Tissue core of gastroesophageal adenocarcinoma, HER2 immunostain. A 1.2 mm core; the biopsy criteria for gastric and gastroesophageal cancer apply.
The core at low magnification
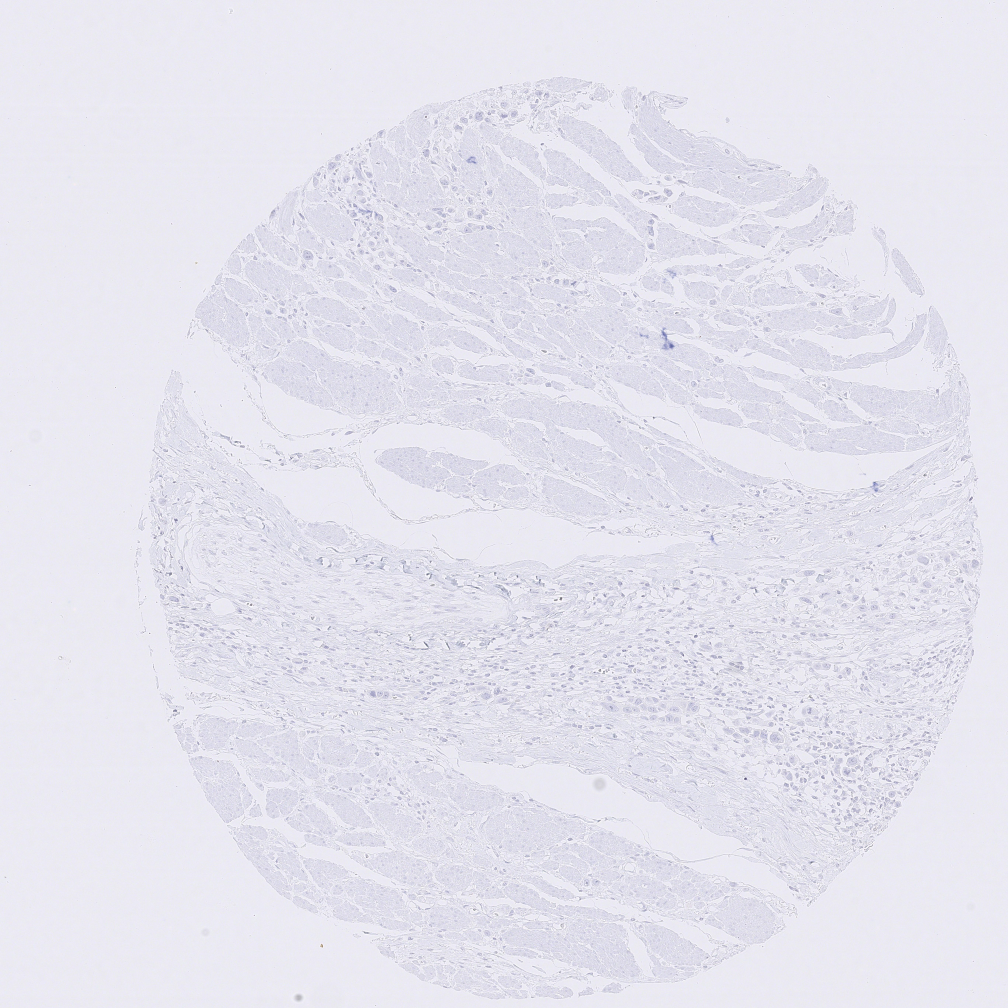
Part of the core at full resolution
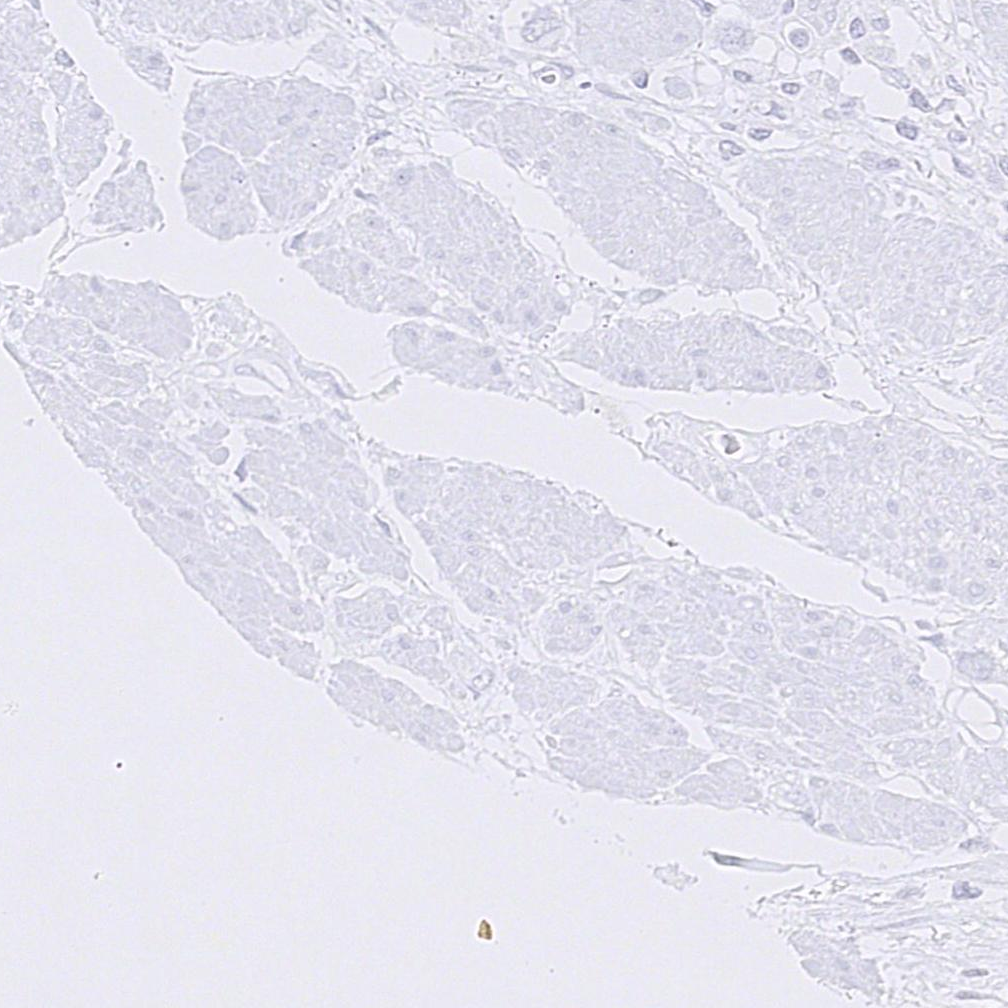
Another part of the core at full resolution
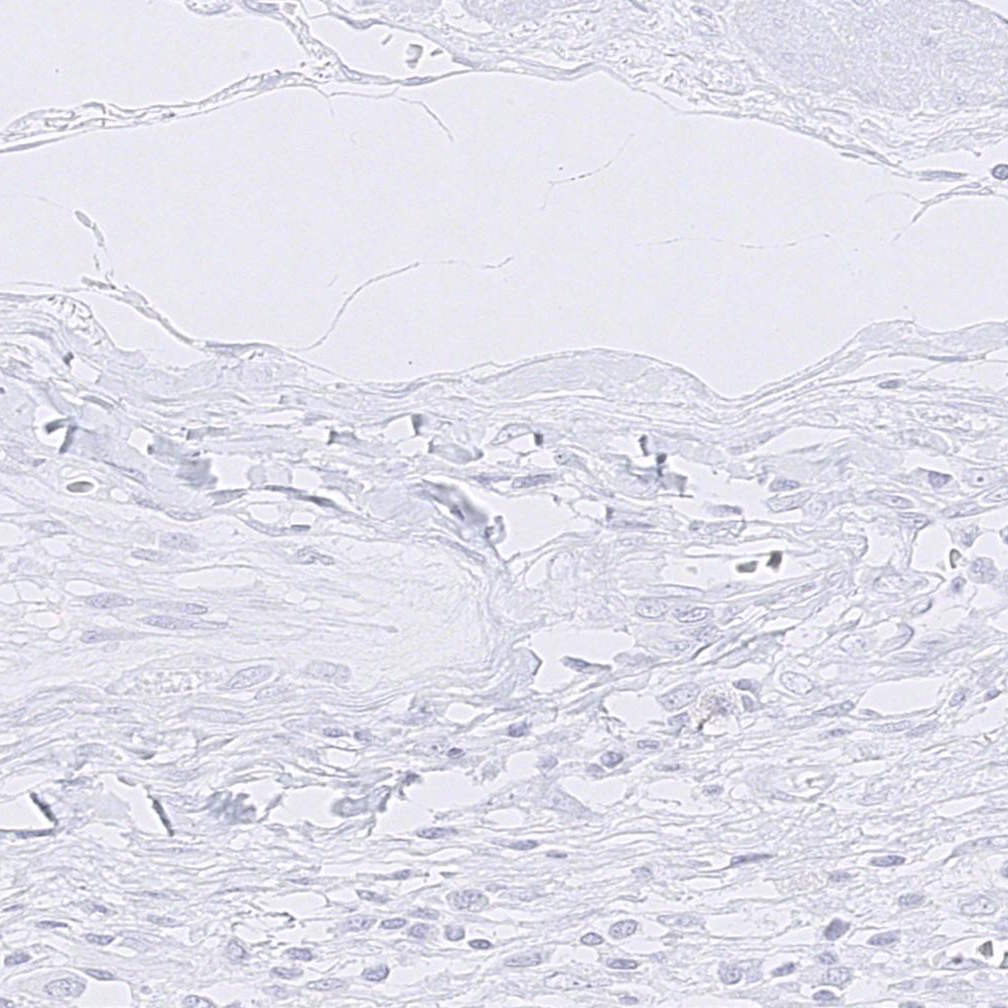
HER2 IHC score: 0
Interpretation: negative